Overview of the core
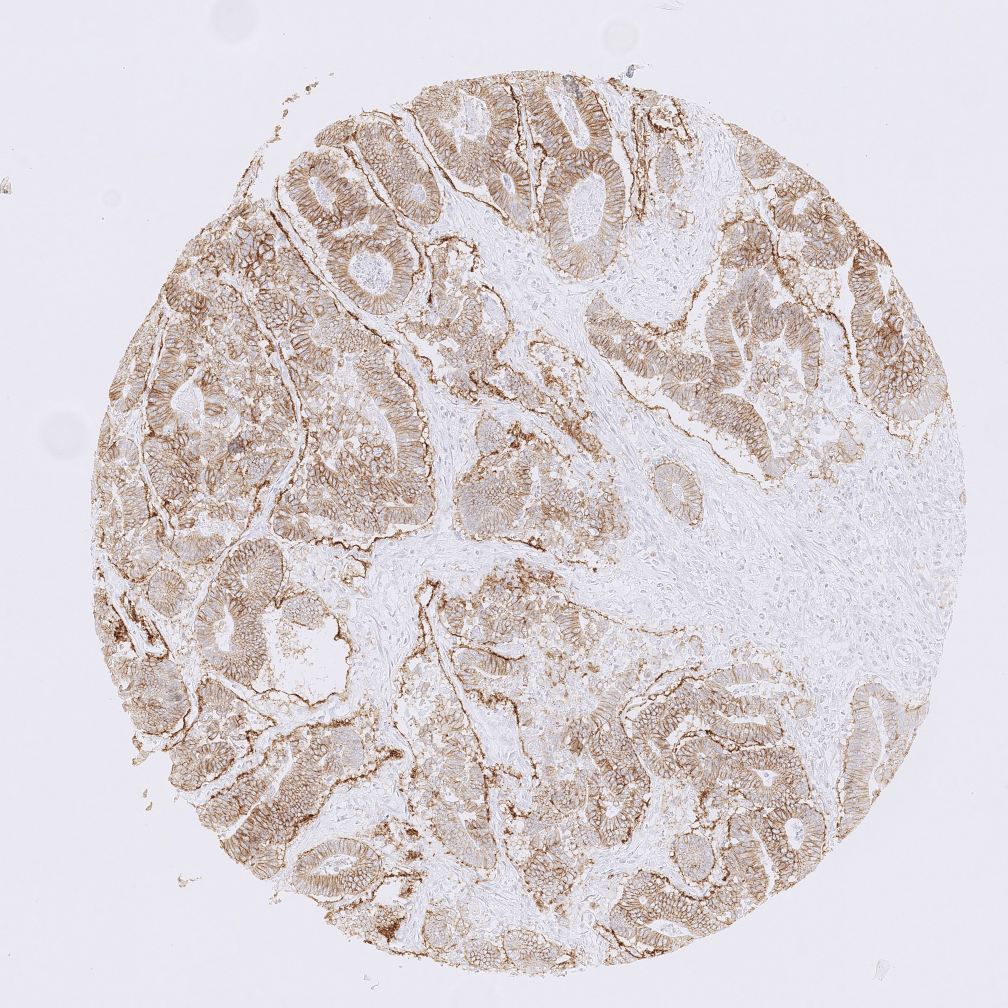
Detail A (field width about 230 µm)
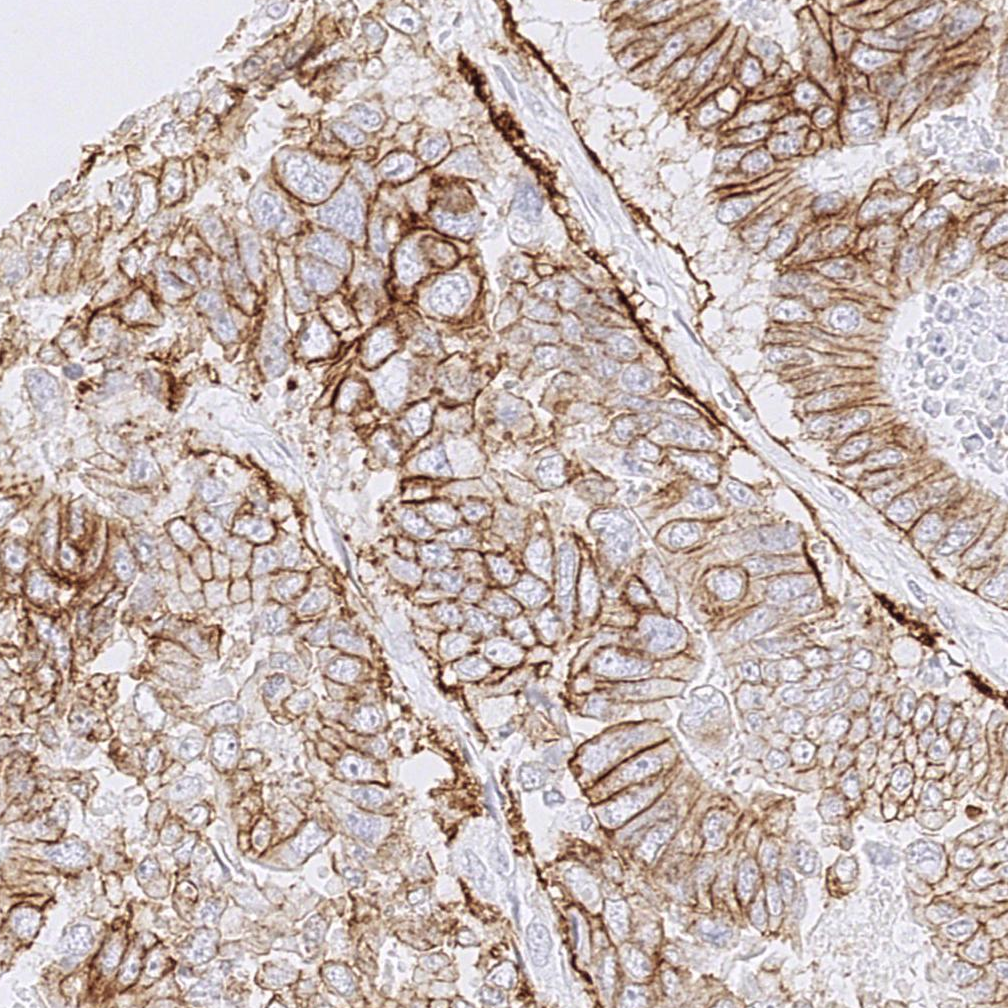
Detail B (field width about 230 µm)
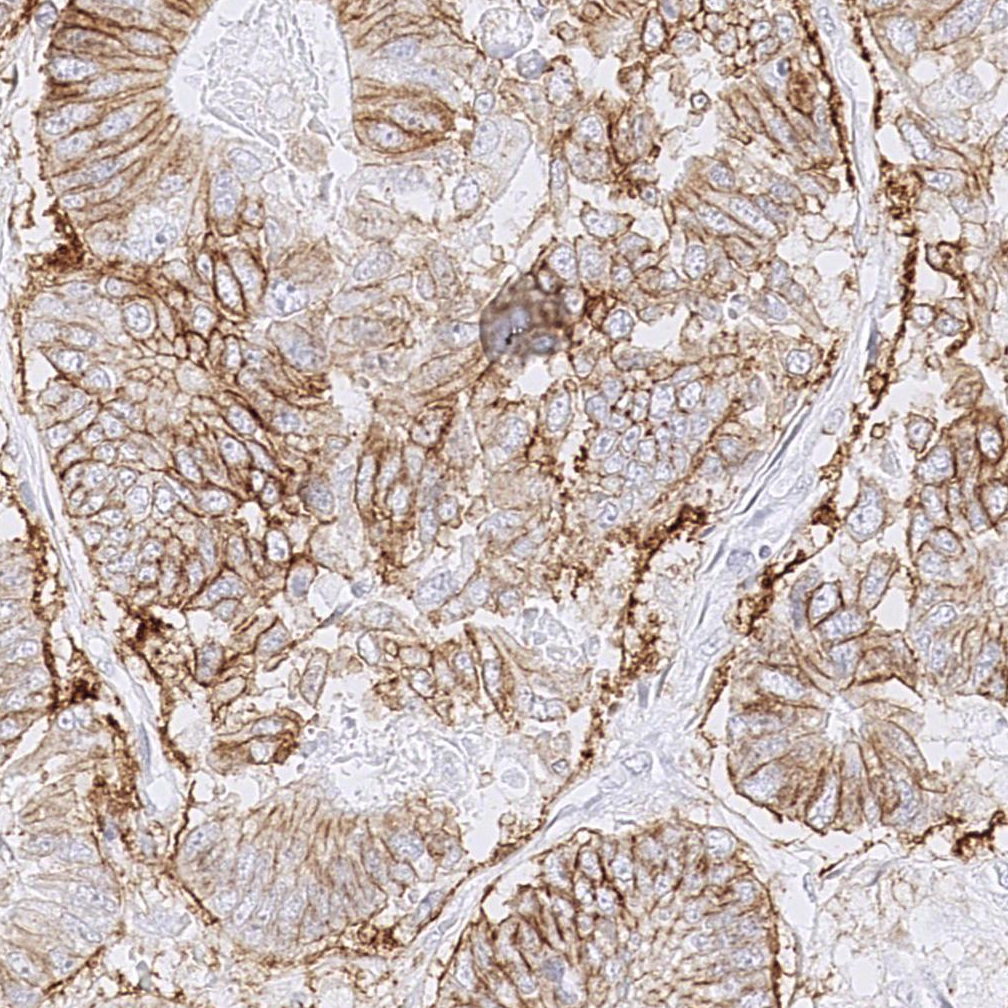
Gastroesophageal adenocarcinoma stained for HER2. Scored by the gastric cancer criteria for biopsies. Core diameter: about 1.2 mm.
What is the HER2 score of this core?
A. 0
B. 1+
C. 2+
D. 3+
D. 3+